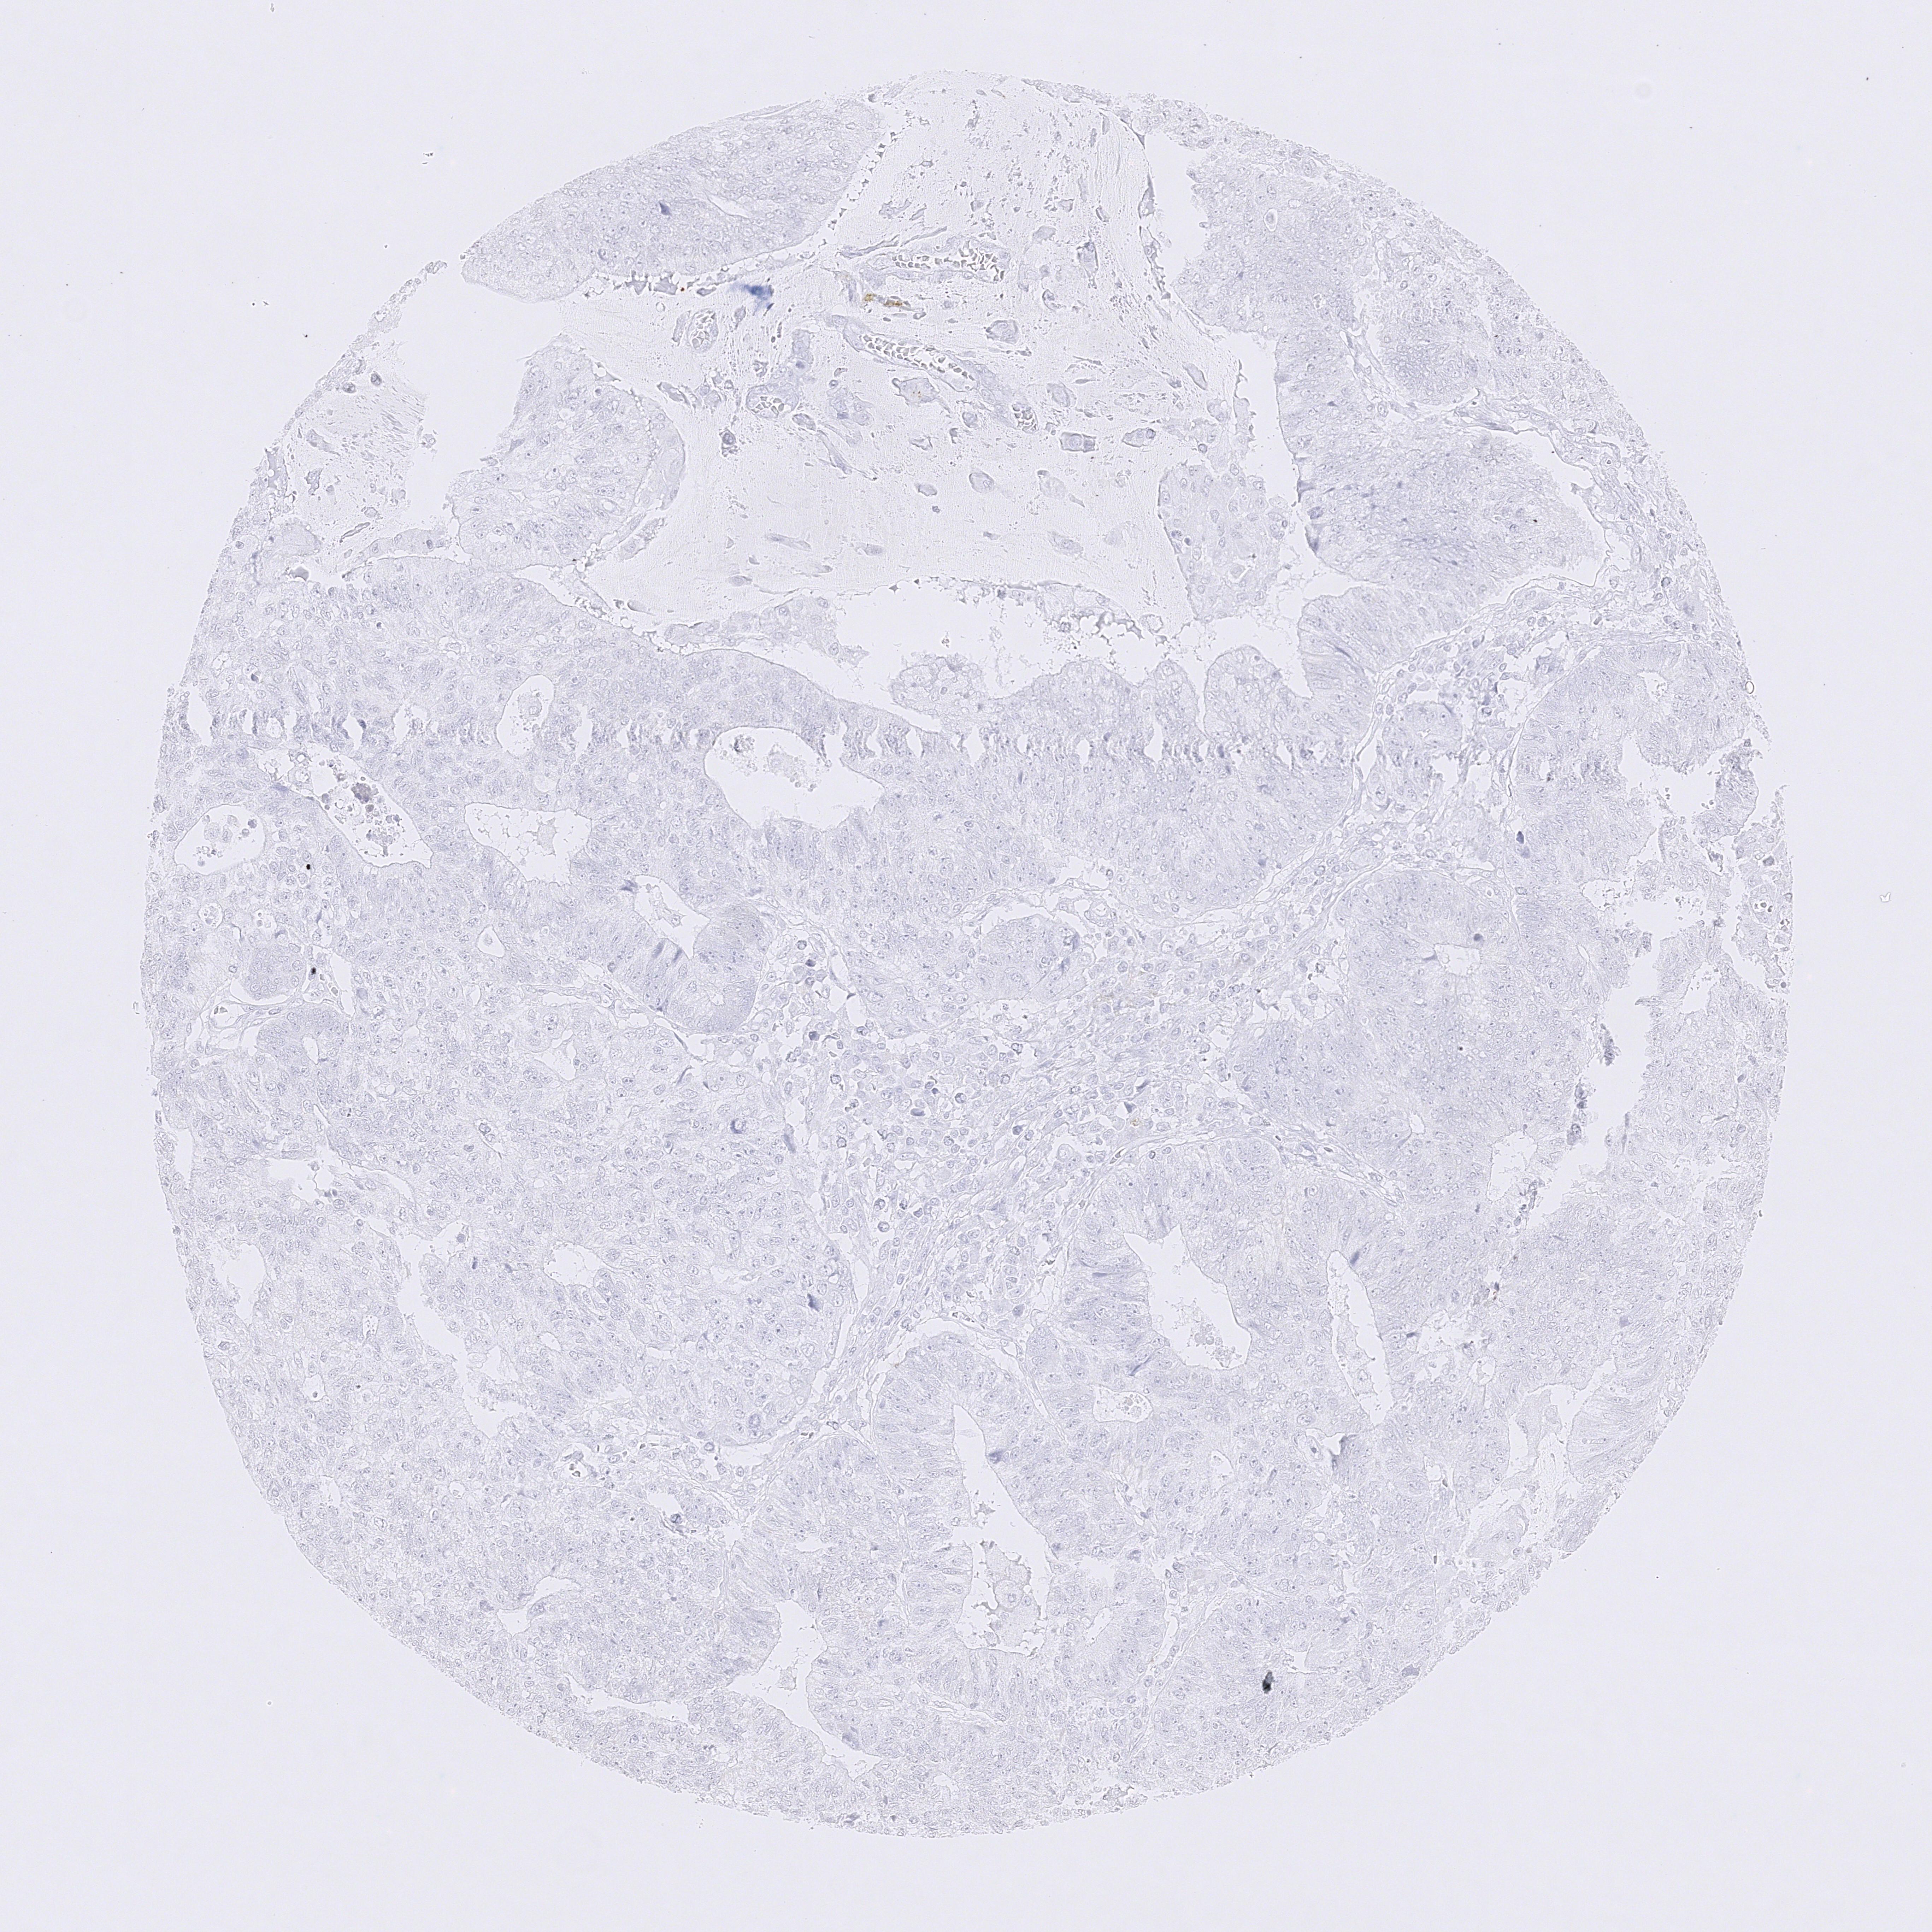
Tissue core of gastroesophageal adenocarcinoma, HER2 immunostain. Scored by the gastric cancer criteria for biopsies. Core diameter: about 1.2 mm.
HER2 score: 0
Interpretation: negative